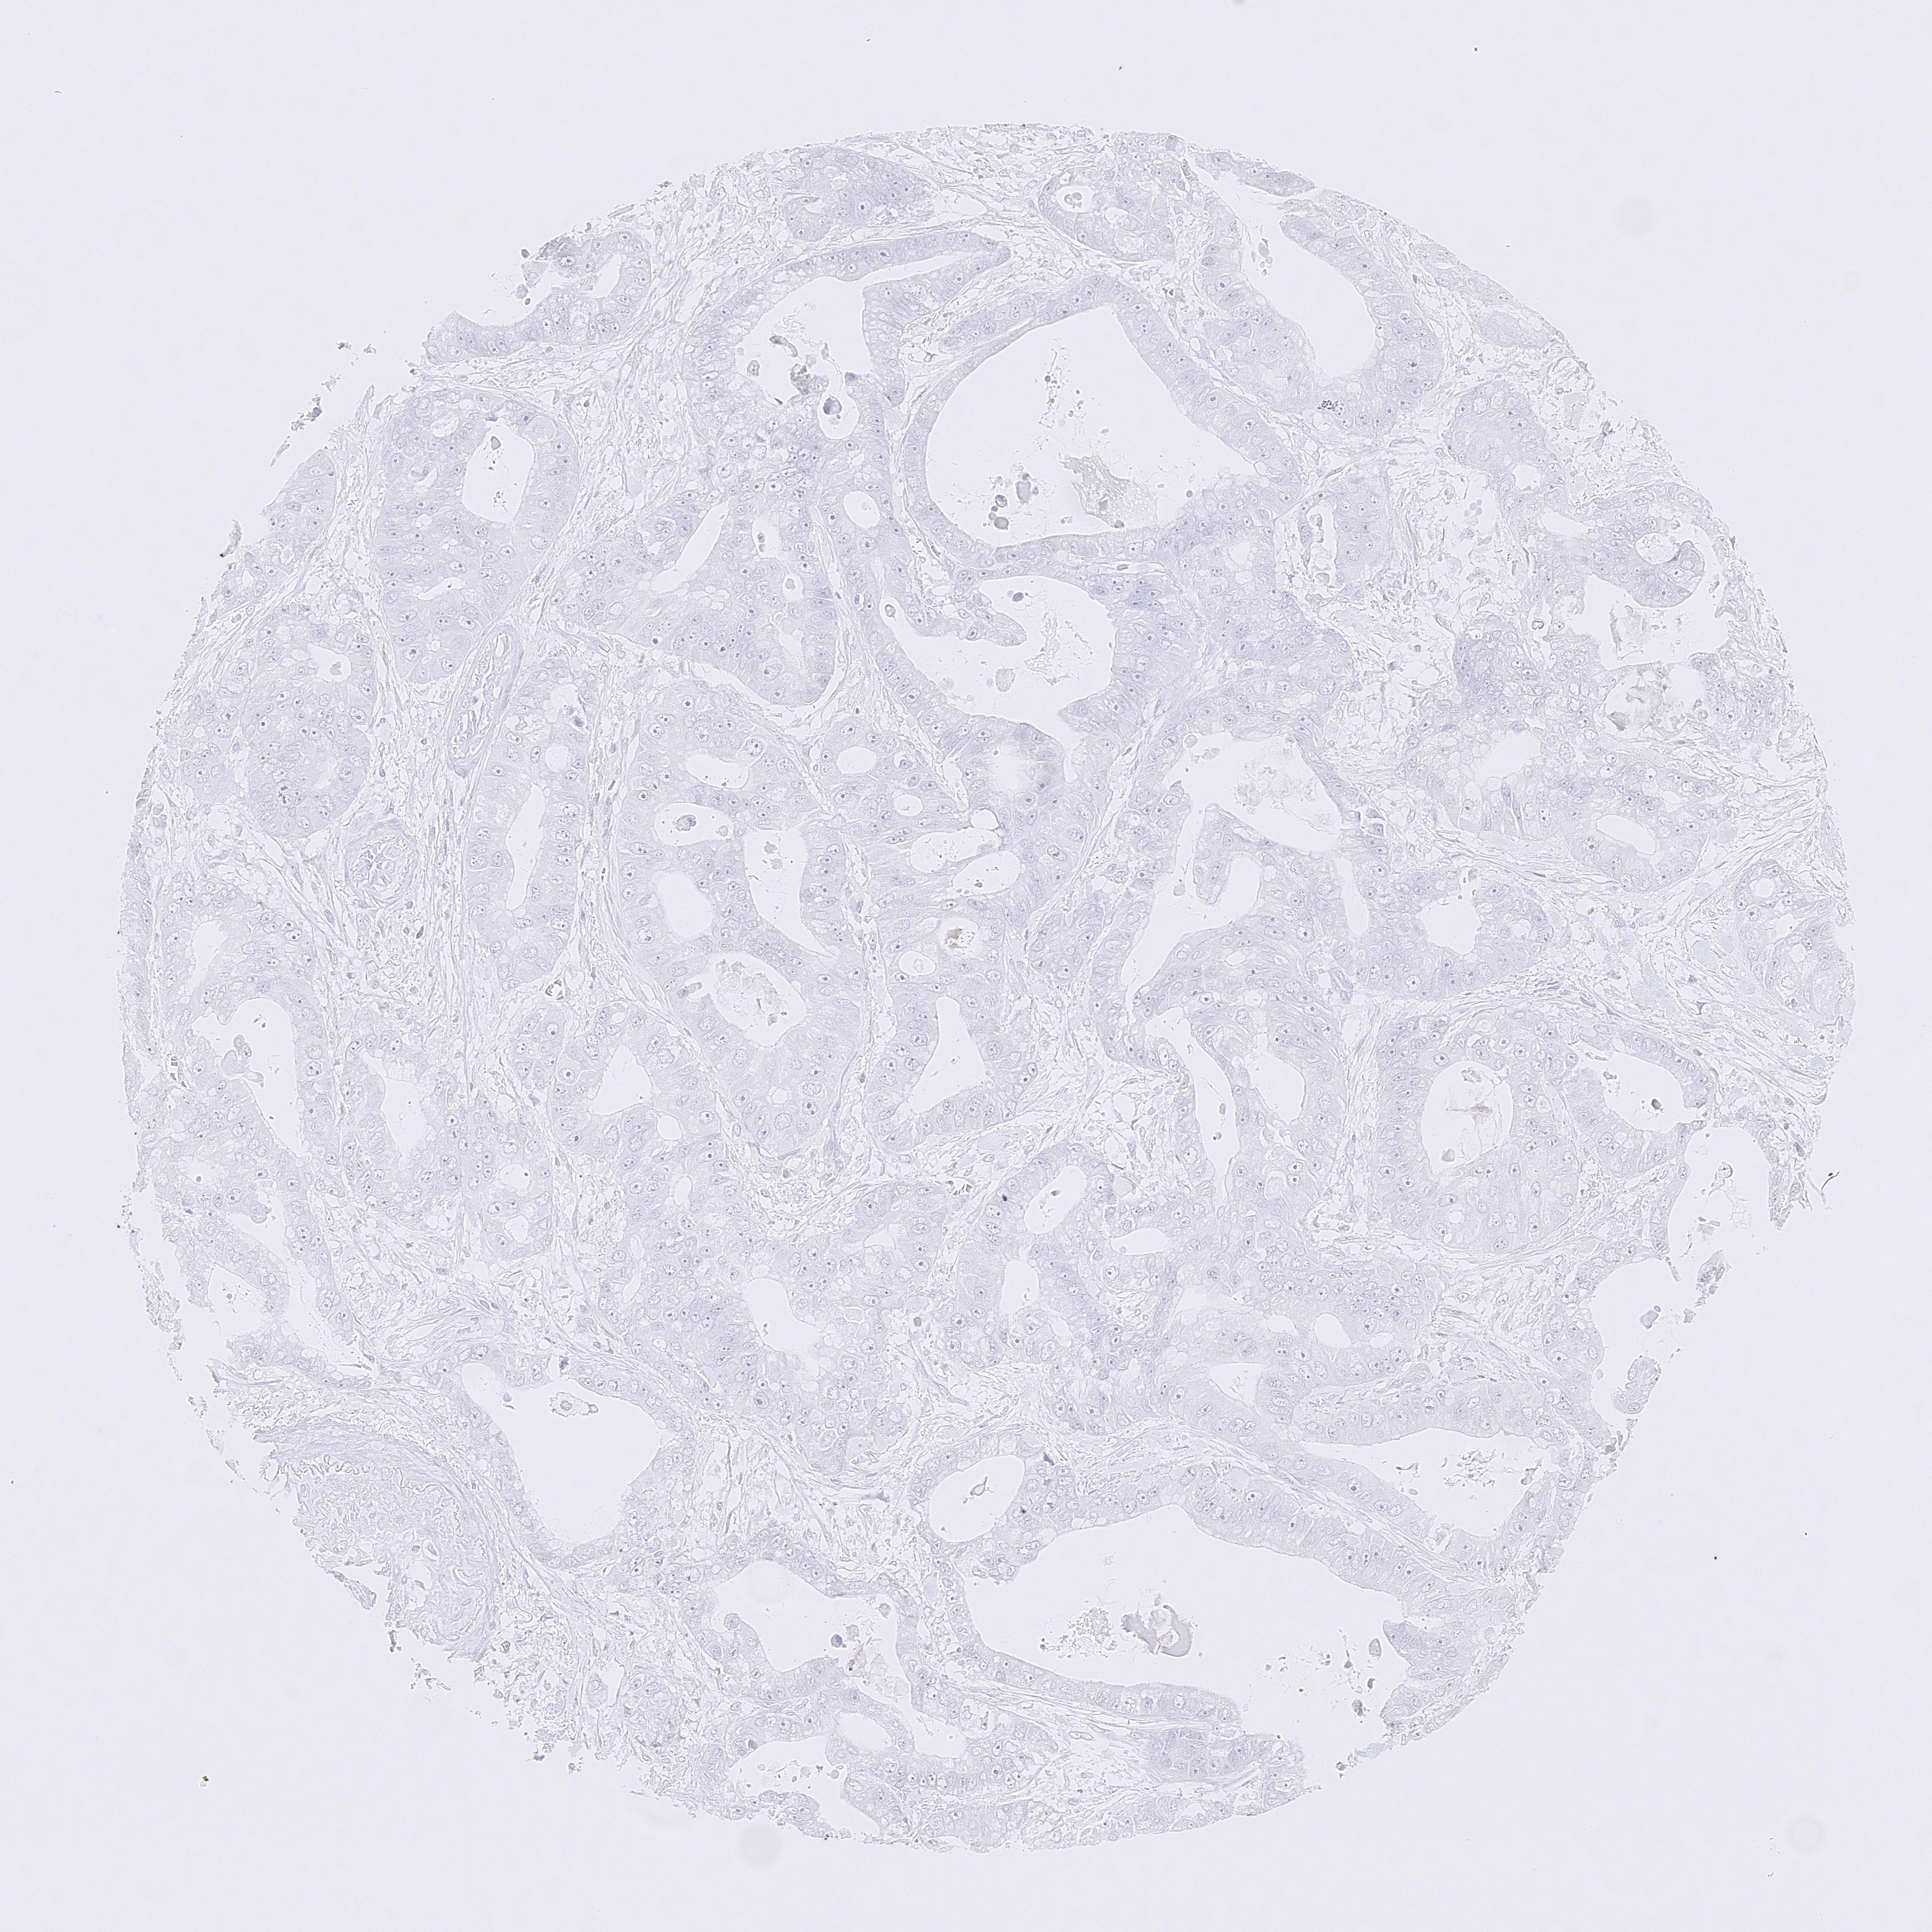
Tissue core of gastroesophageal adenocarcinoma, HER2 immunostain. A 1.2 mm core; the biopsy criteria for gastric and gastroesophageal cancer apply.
HER2 score: 0, negative. This score means no group of 5 or more tumor cells with membrane staining.